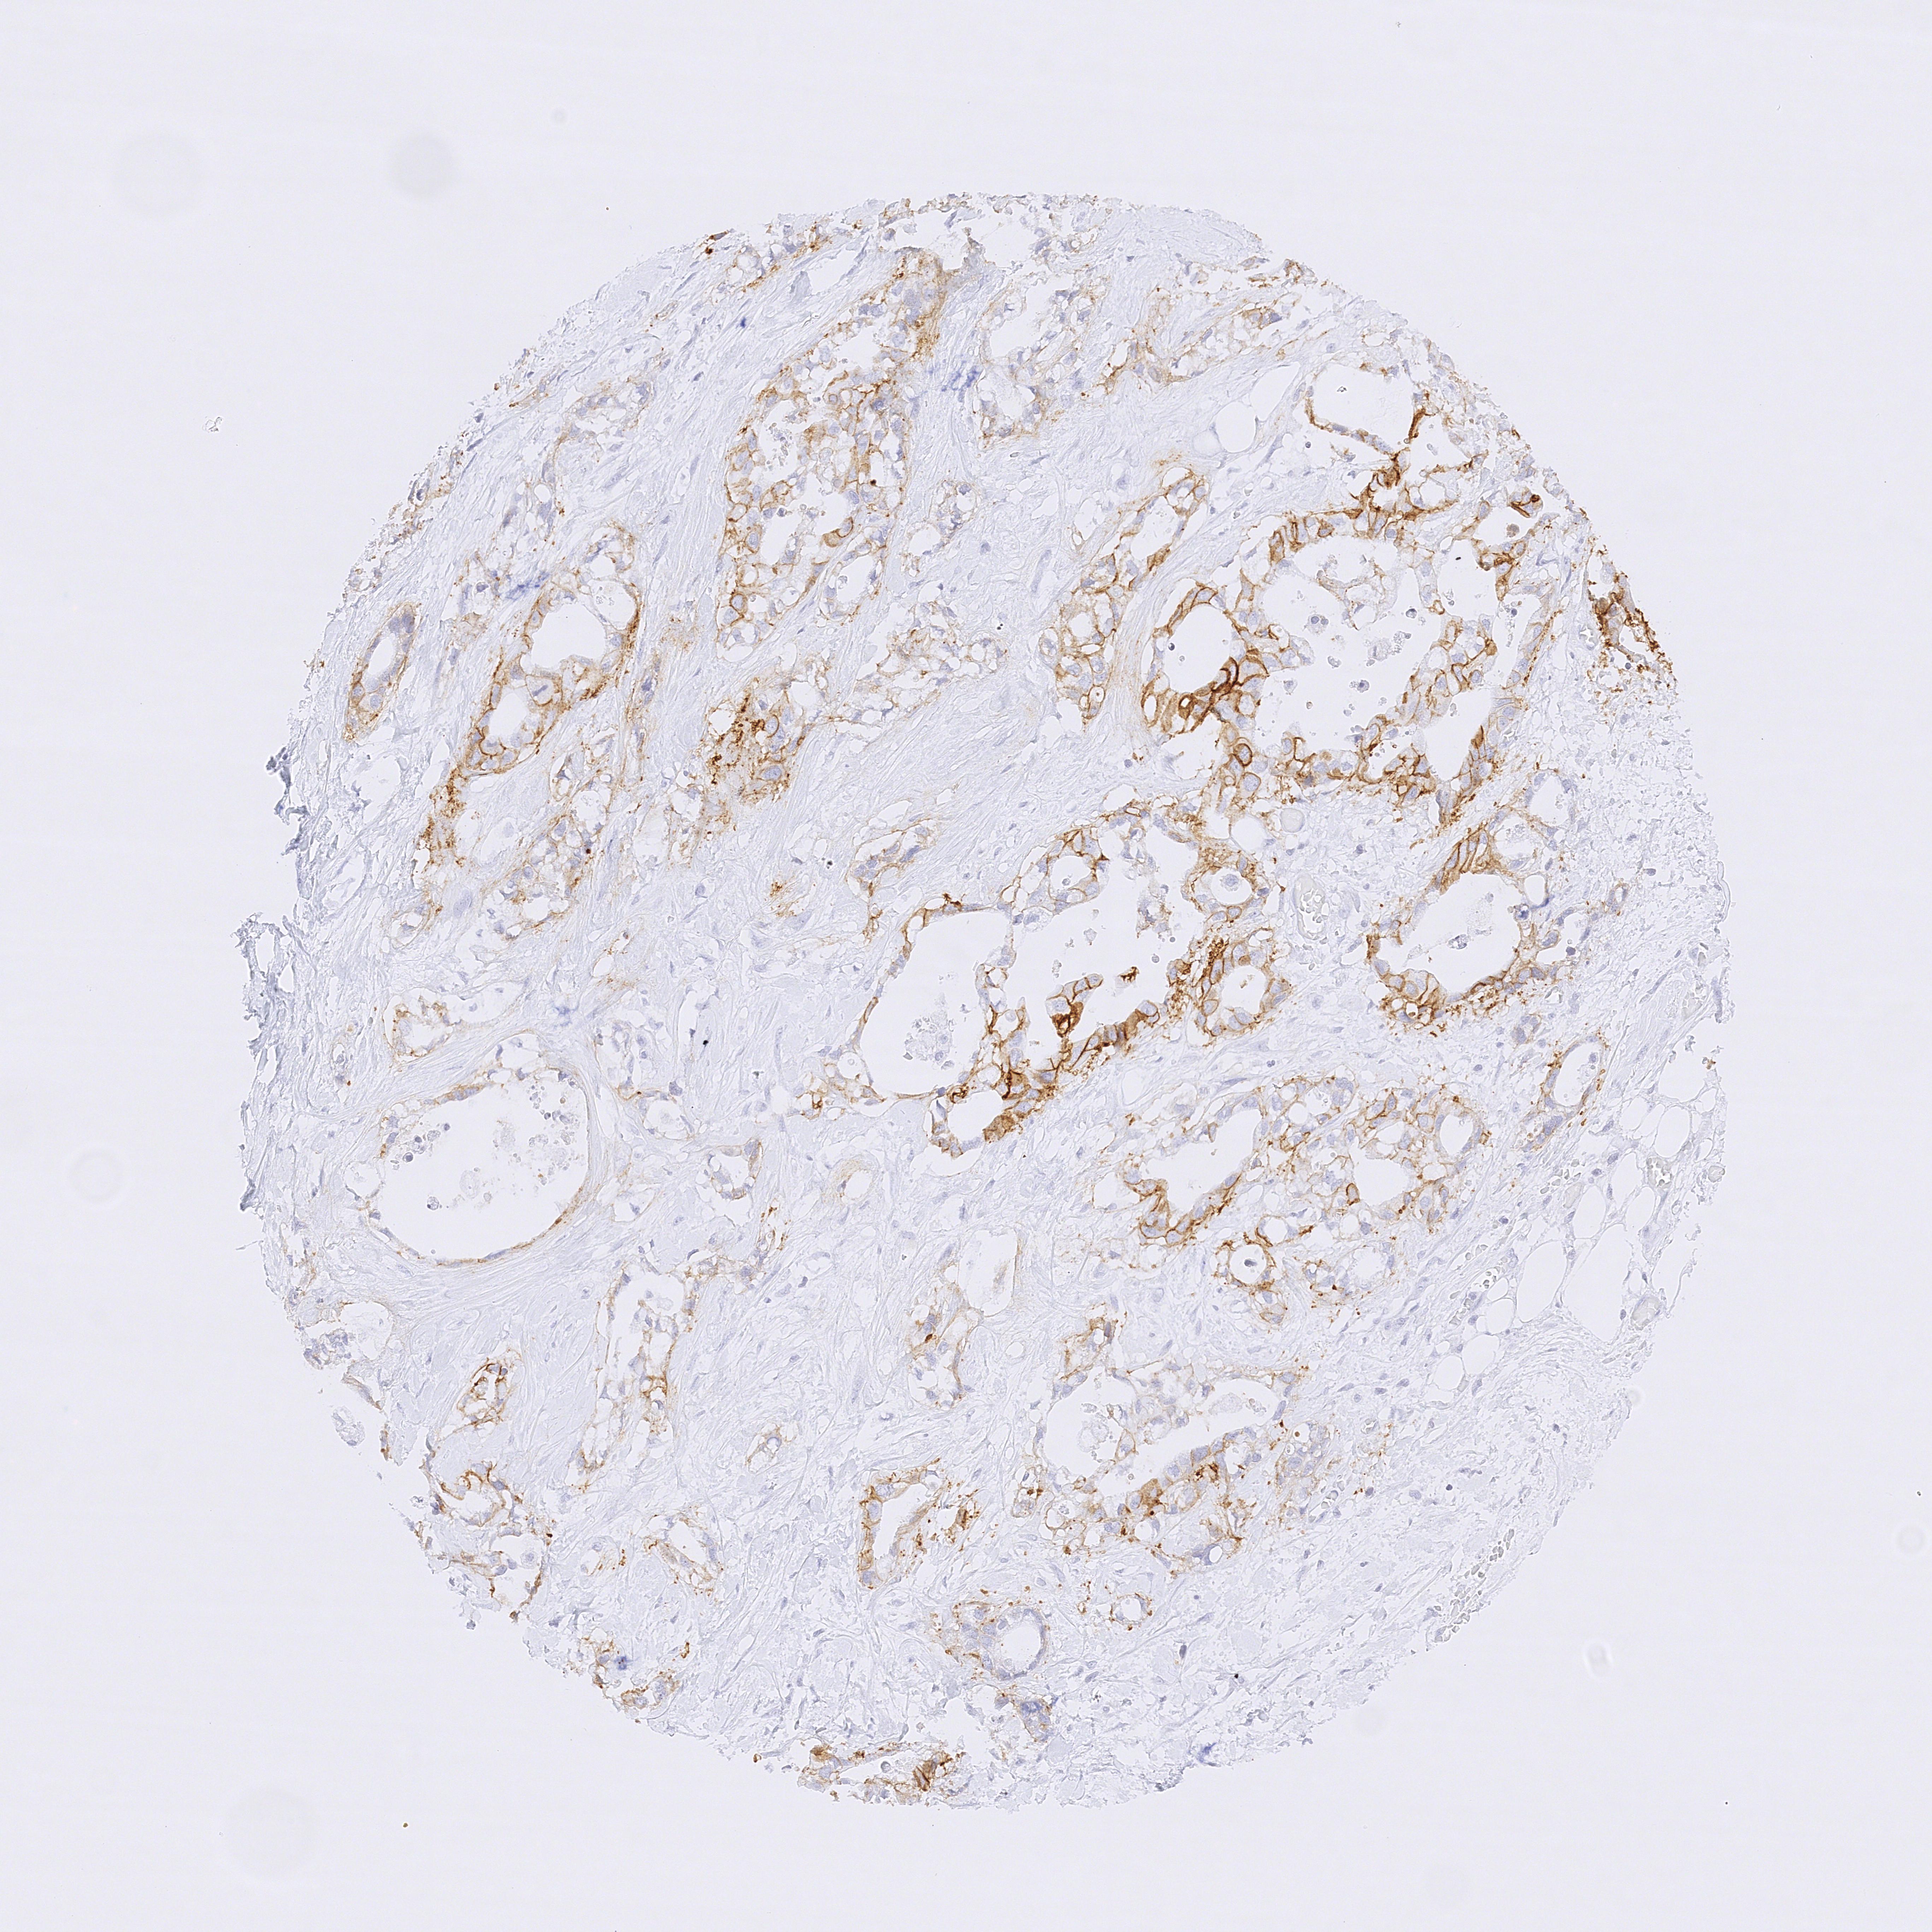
Tissue core of gastroesophageal adenocarcinoma, HER2 immunostain.
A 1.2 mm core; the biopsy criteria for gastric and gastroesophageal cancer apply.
Score 3+, which is positive.